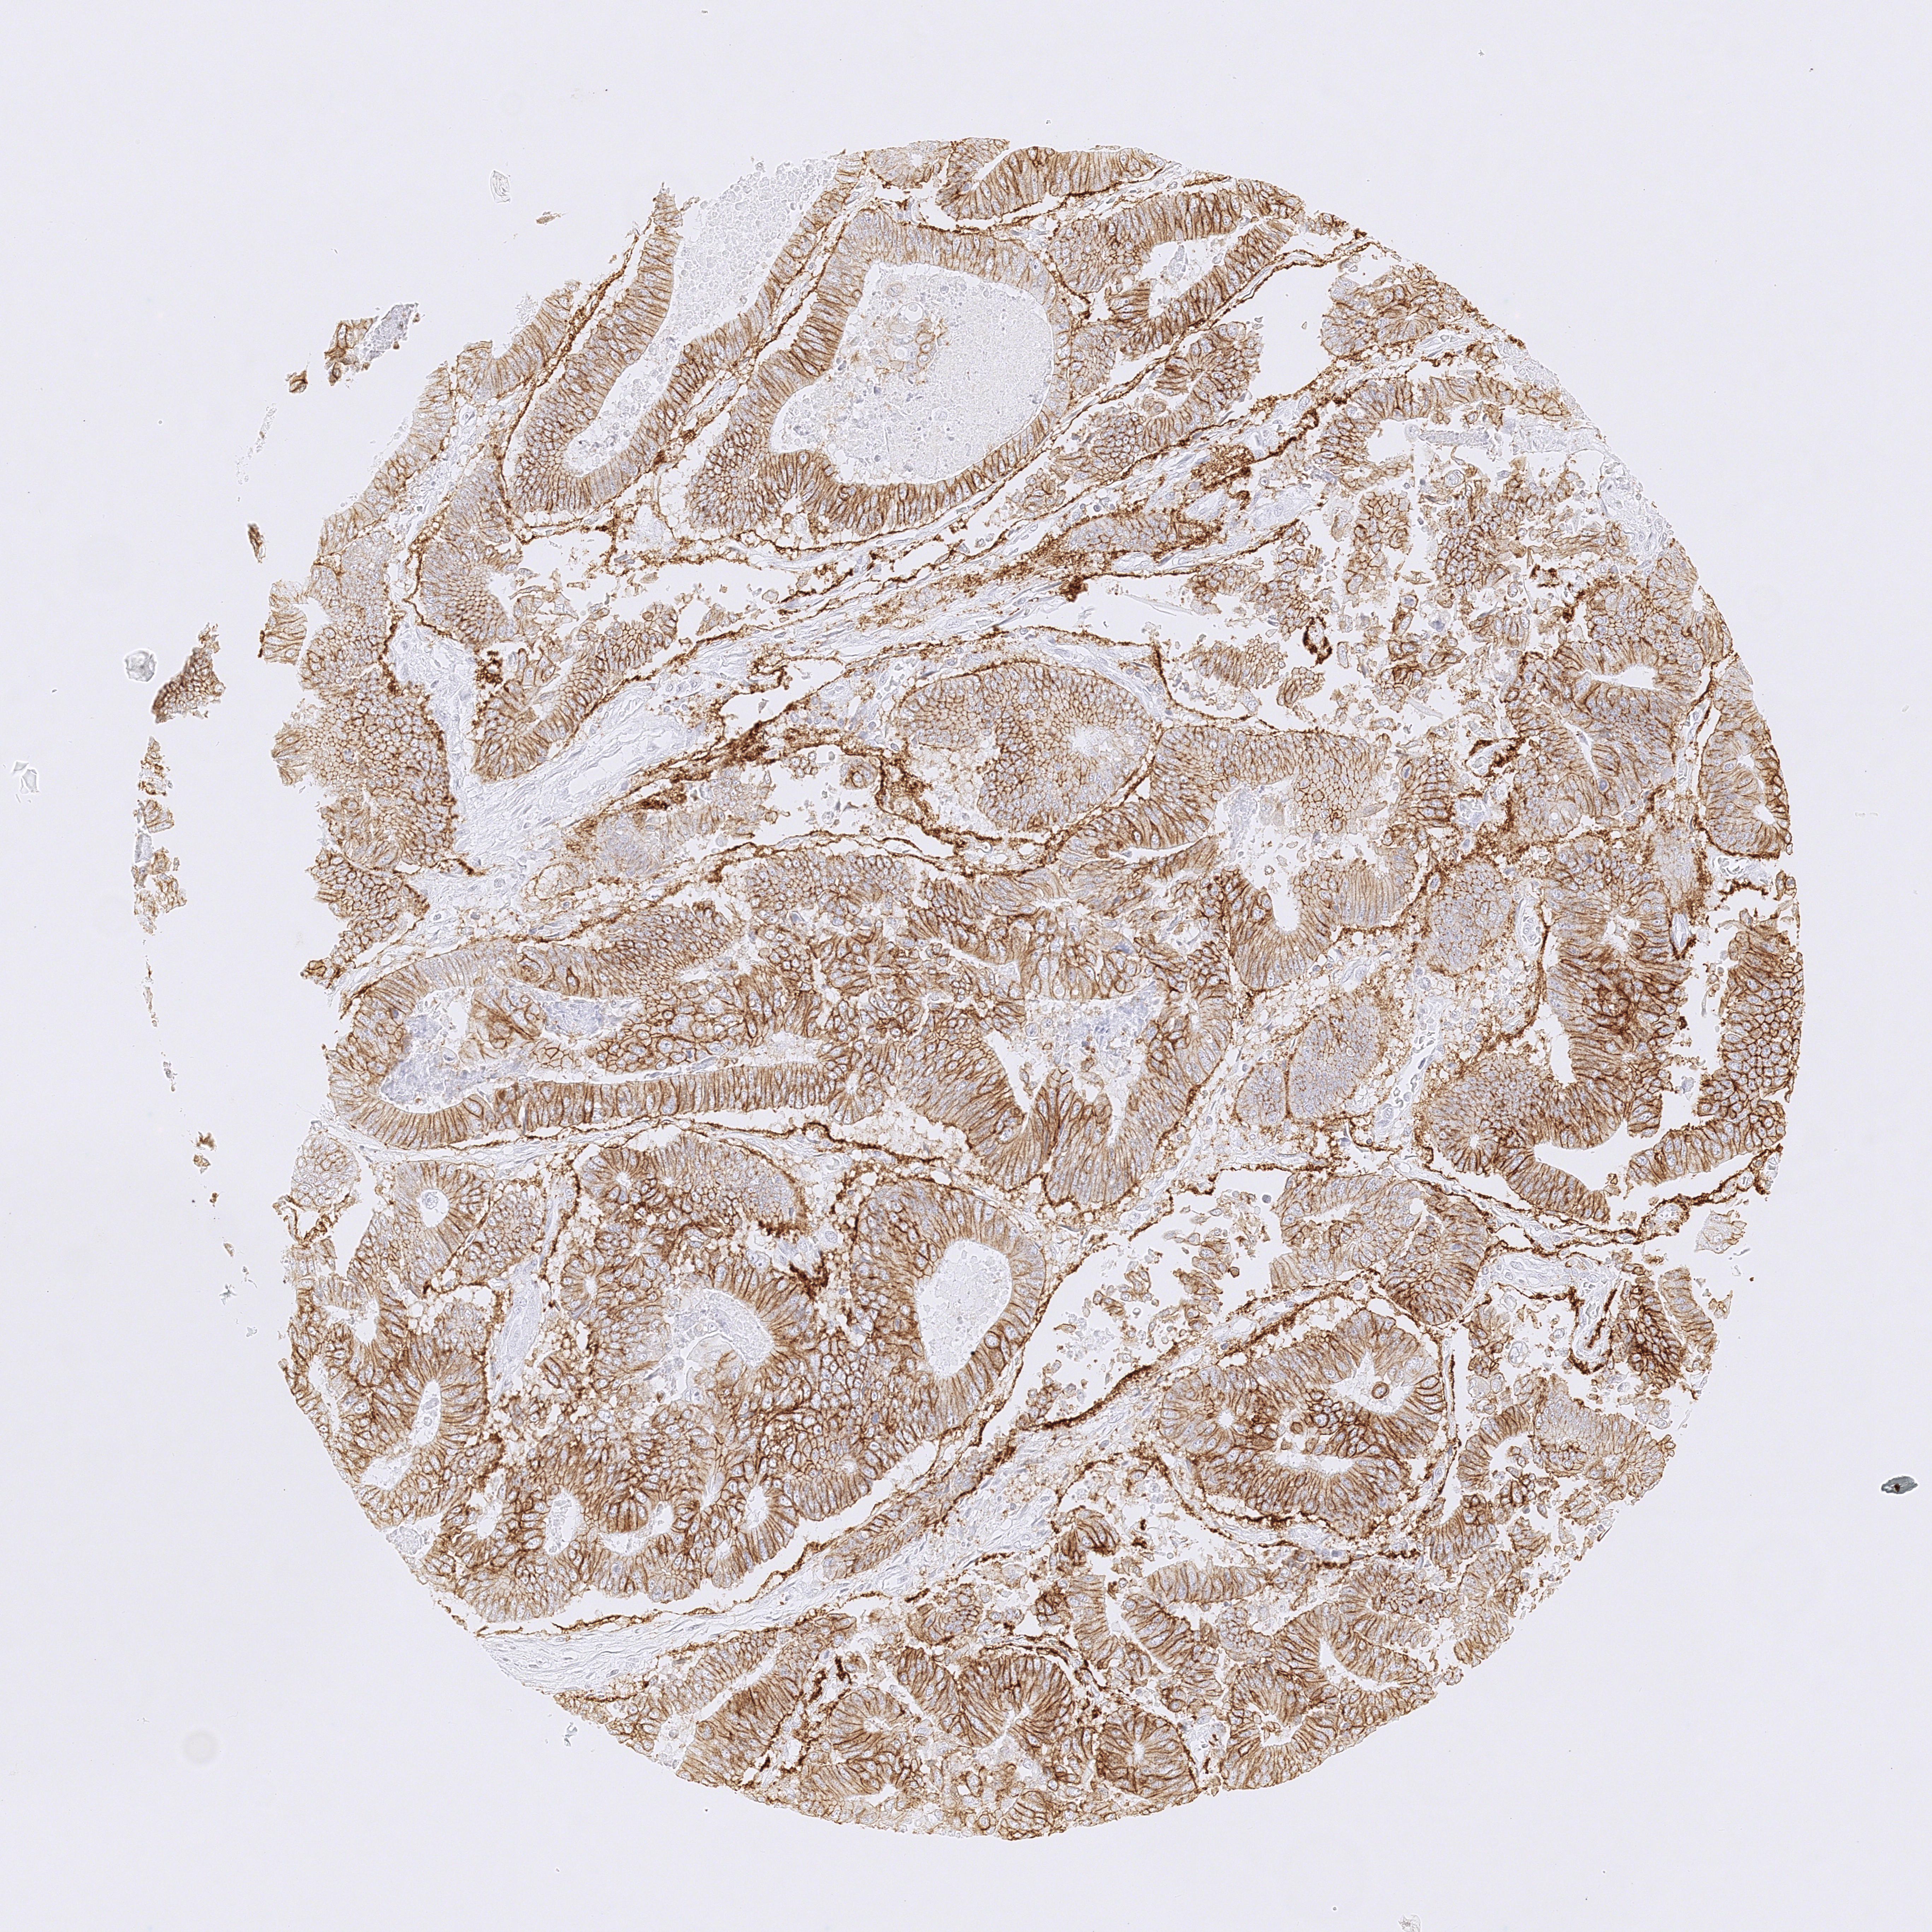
Gastroesophageal adenocarcinoma stained for HER2.
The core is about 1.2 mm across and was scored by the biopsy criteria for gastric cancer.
IHC score 3+, defined as a cluster of 5 or more tumor cells with strong membrane staining, complete, basolateral or lateral. The result is positive.